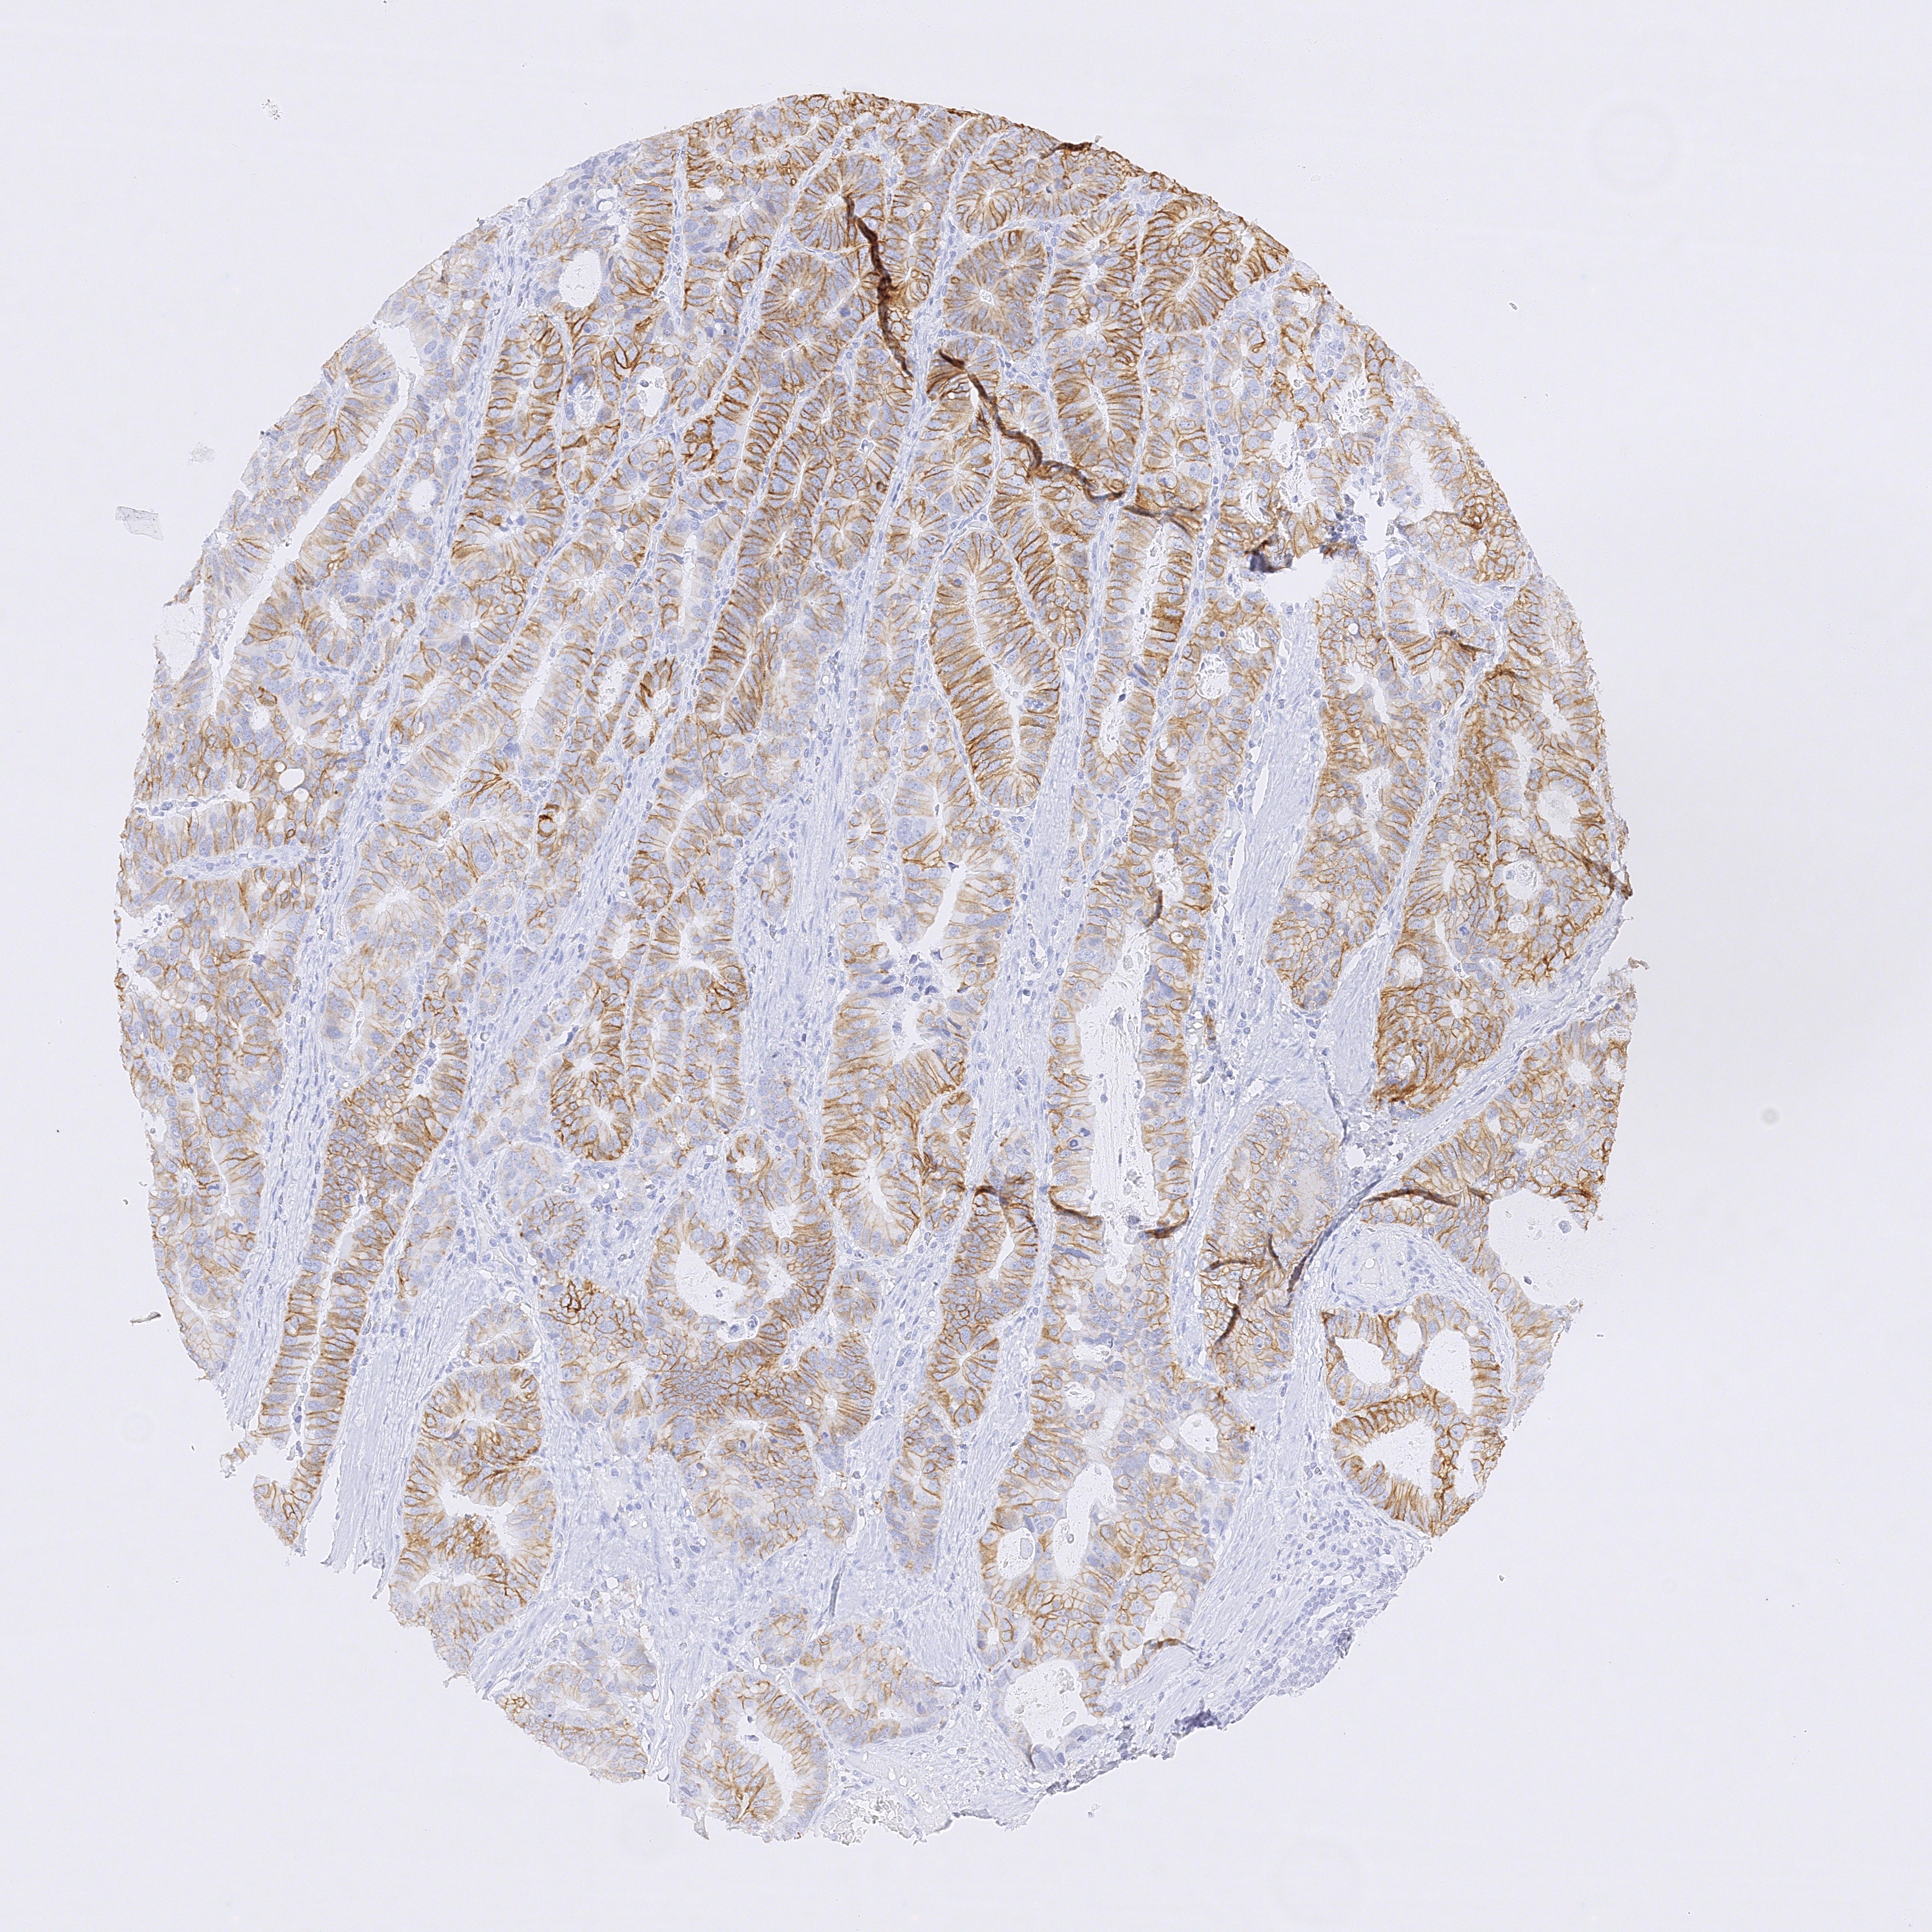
Tissue core of gastroesophageal adenocarcinoma, HER2 immunostain.
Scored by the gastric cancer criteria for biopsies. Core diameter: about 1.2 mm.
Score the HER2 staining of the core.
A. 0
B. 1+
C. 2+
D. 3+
C. 2+
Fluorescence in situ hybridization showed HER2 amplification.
The final HER2 status is positive.